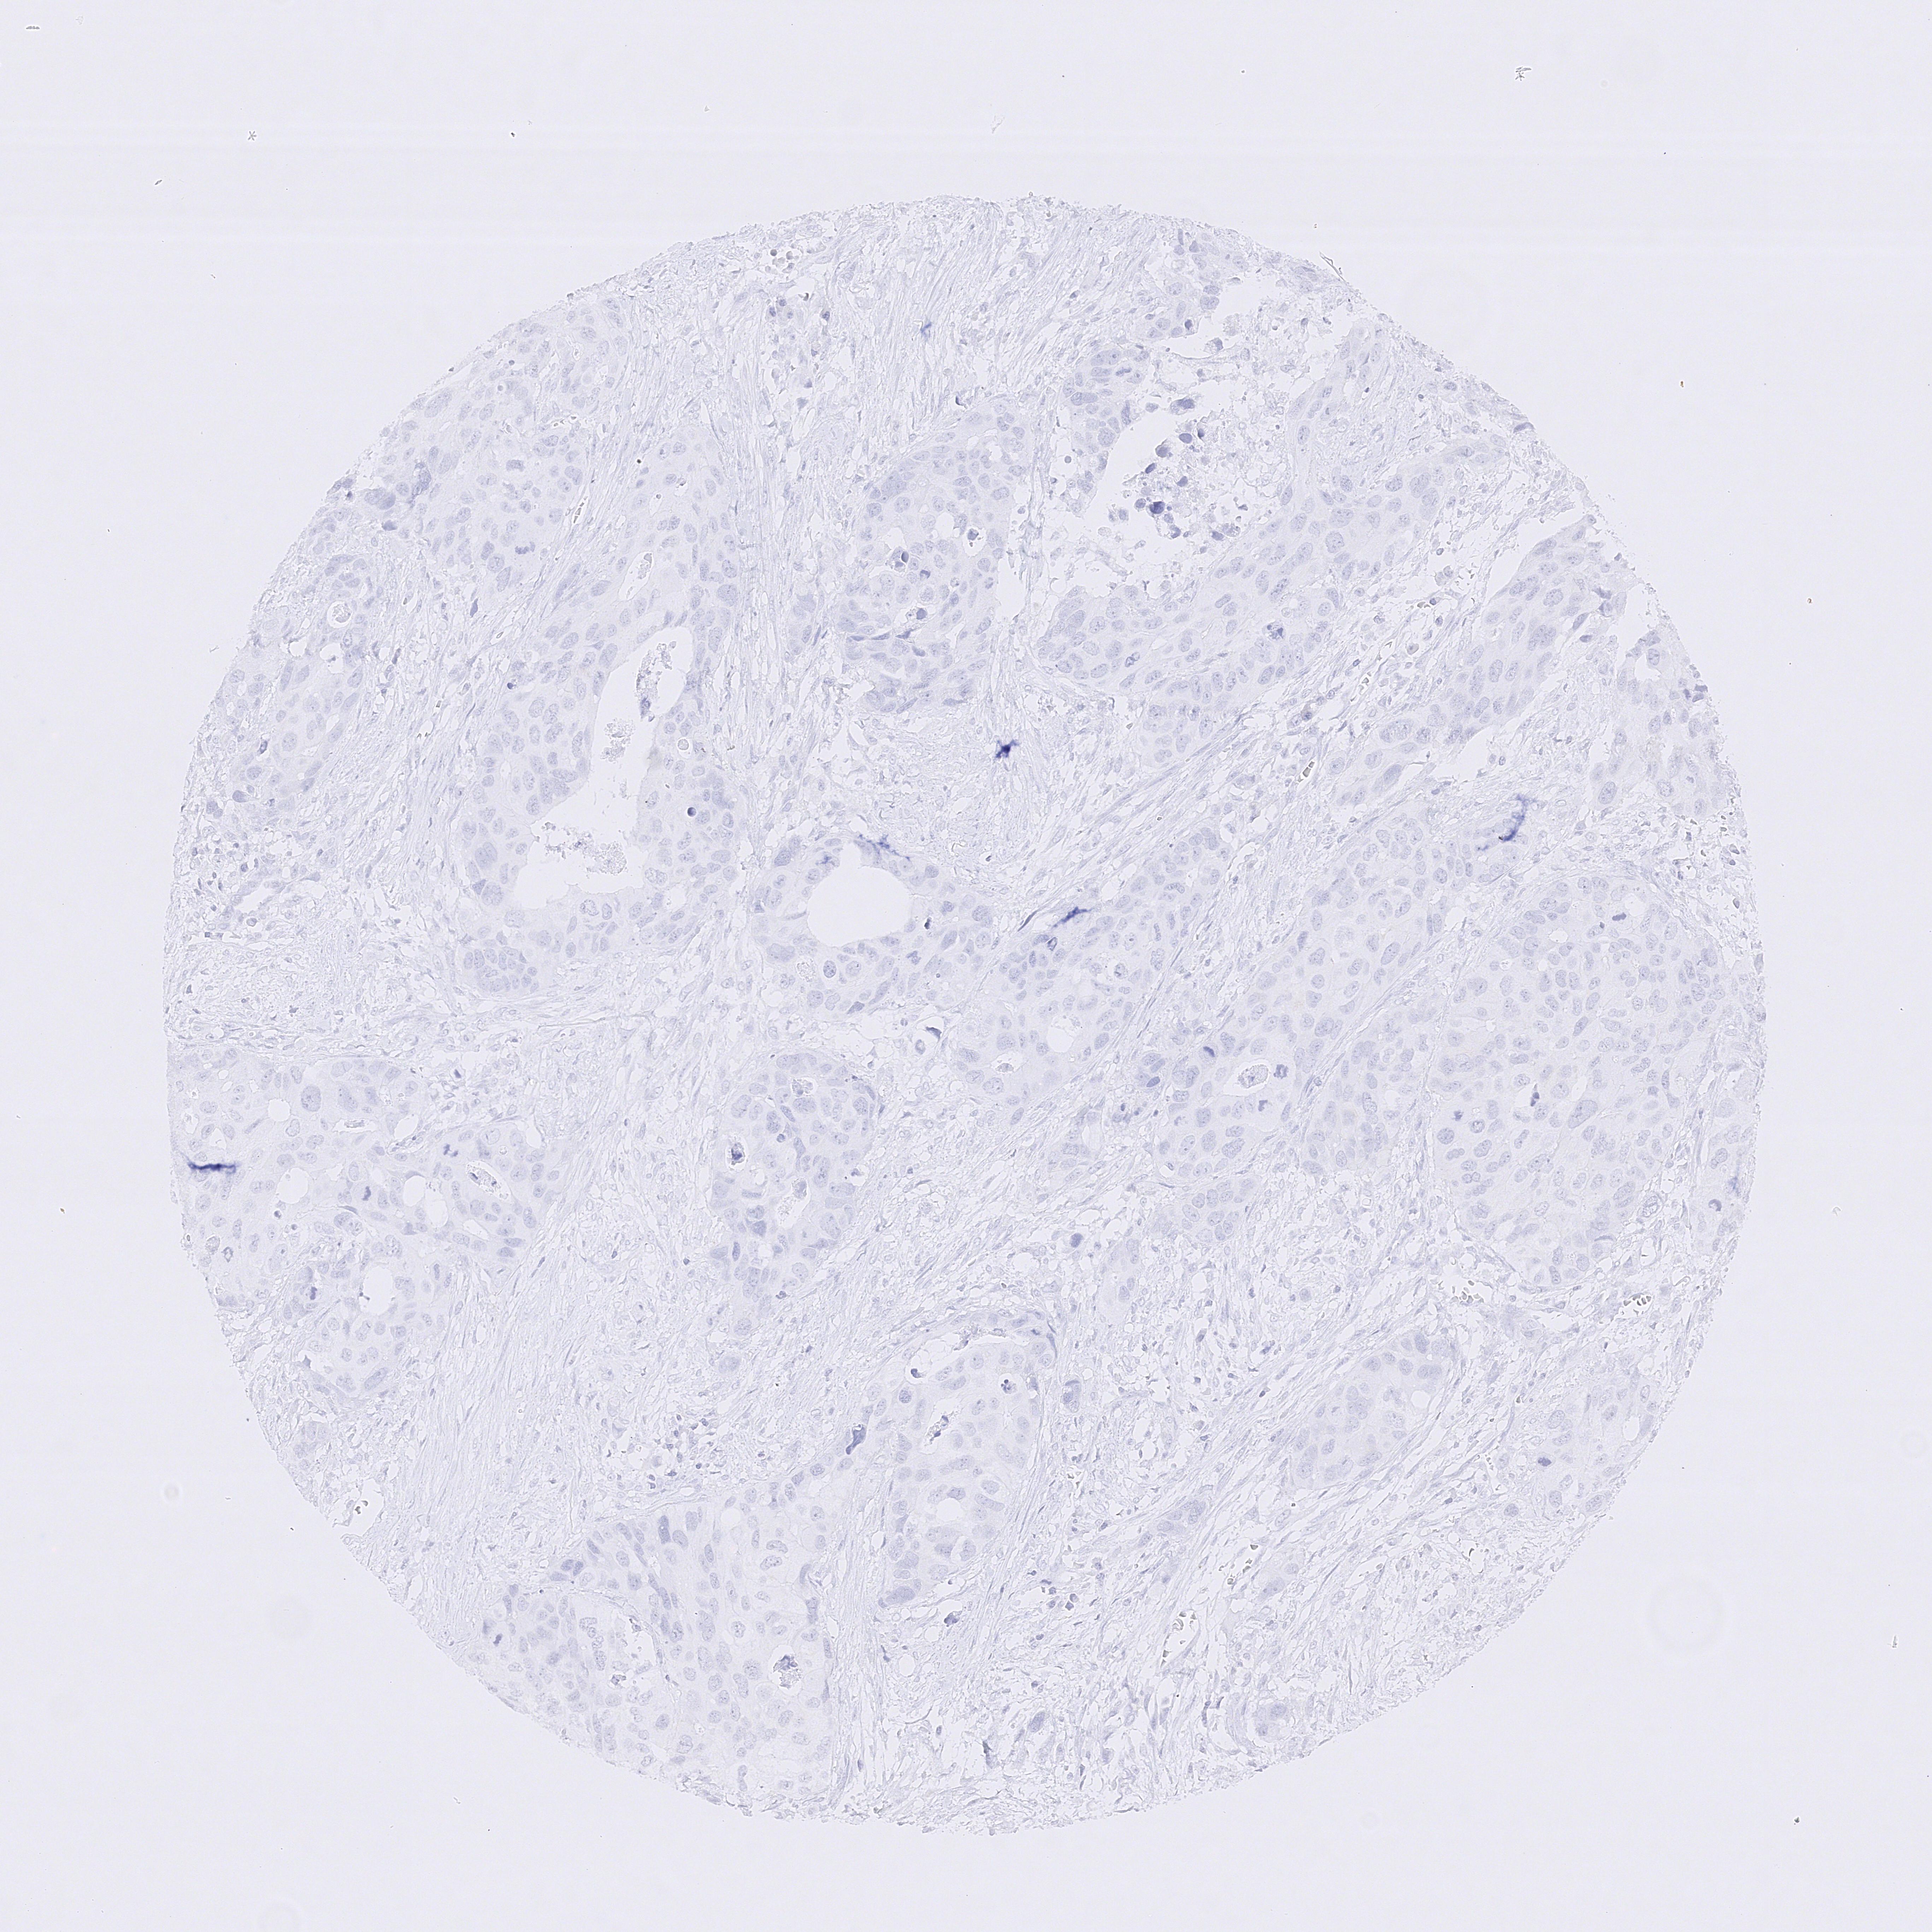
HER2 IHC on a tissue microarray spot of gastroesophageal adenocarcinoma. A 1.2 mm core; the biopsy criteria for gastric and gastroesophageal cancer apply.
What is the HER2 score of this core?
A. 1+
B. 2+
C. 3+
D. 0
D. 0